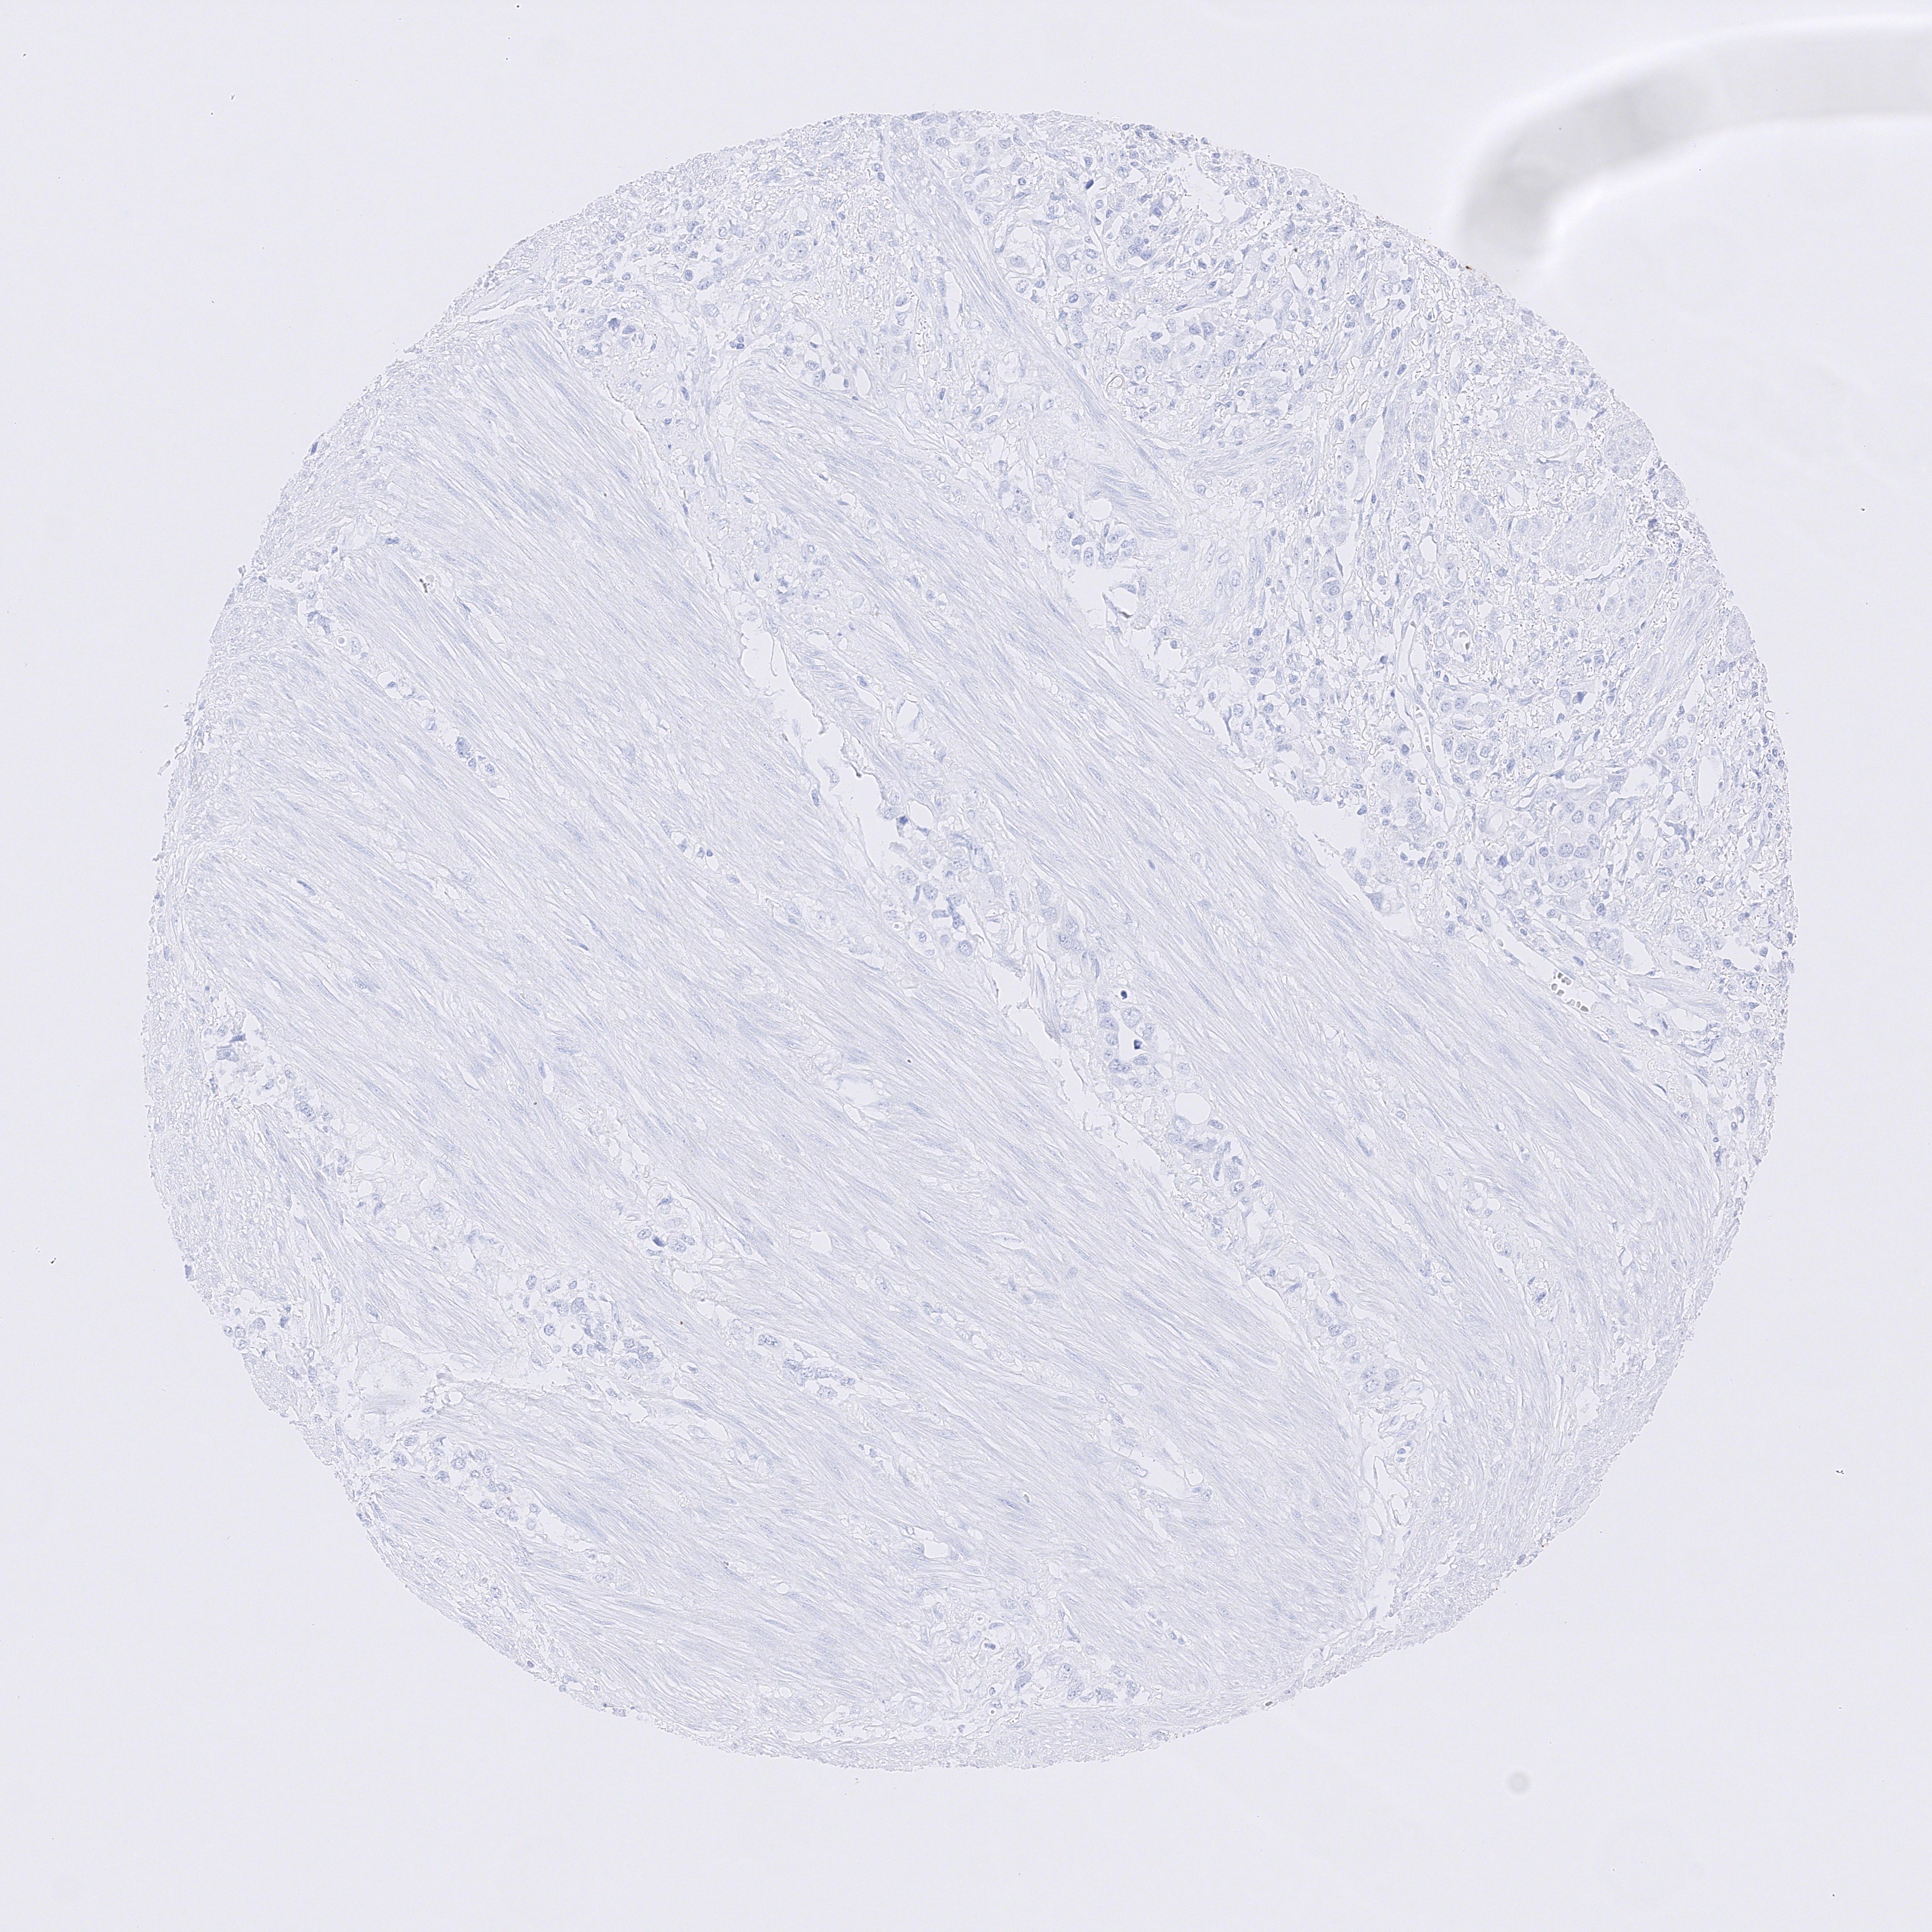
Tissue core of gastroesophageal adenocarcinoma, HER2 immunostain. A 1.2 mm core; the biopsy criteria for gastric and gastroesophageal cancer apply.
HER2 score: 0 (negative).